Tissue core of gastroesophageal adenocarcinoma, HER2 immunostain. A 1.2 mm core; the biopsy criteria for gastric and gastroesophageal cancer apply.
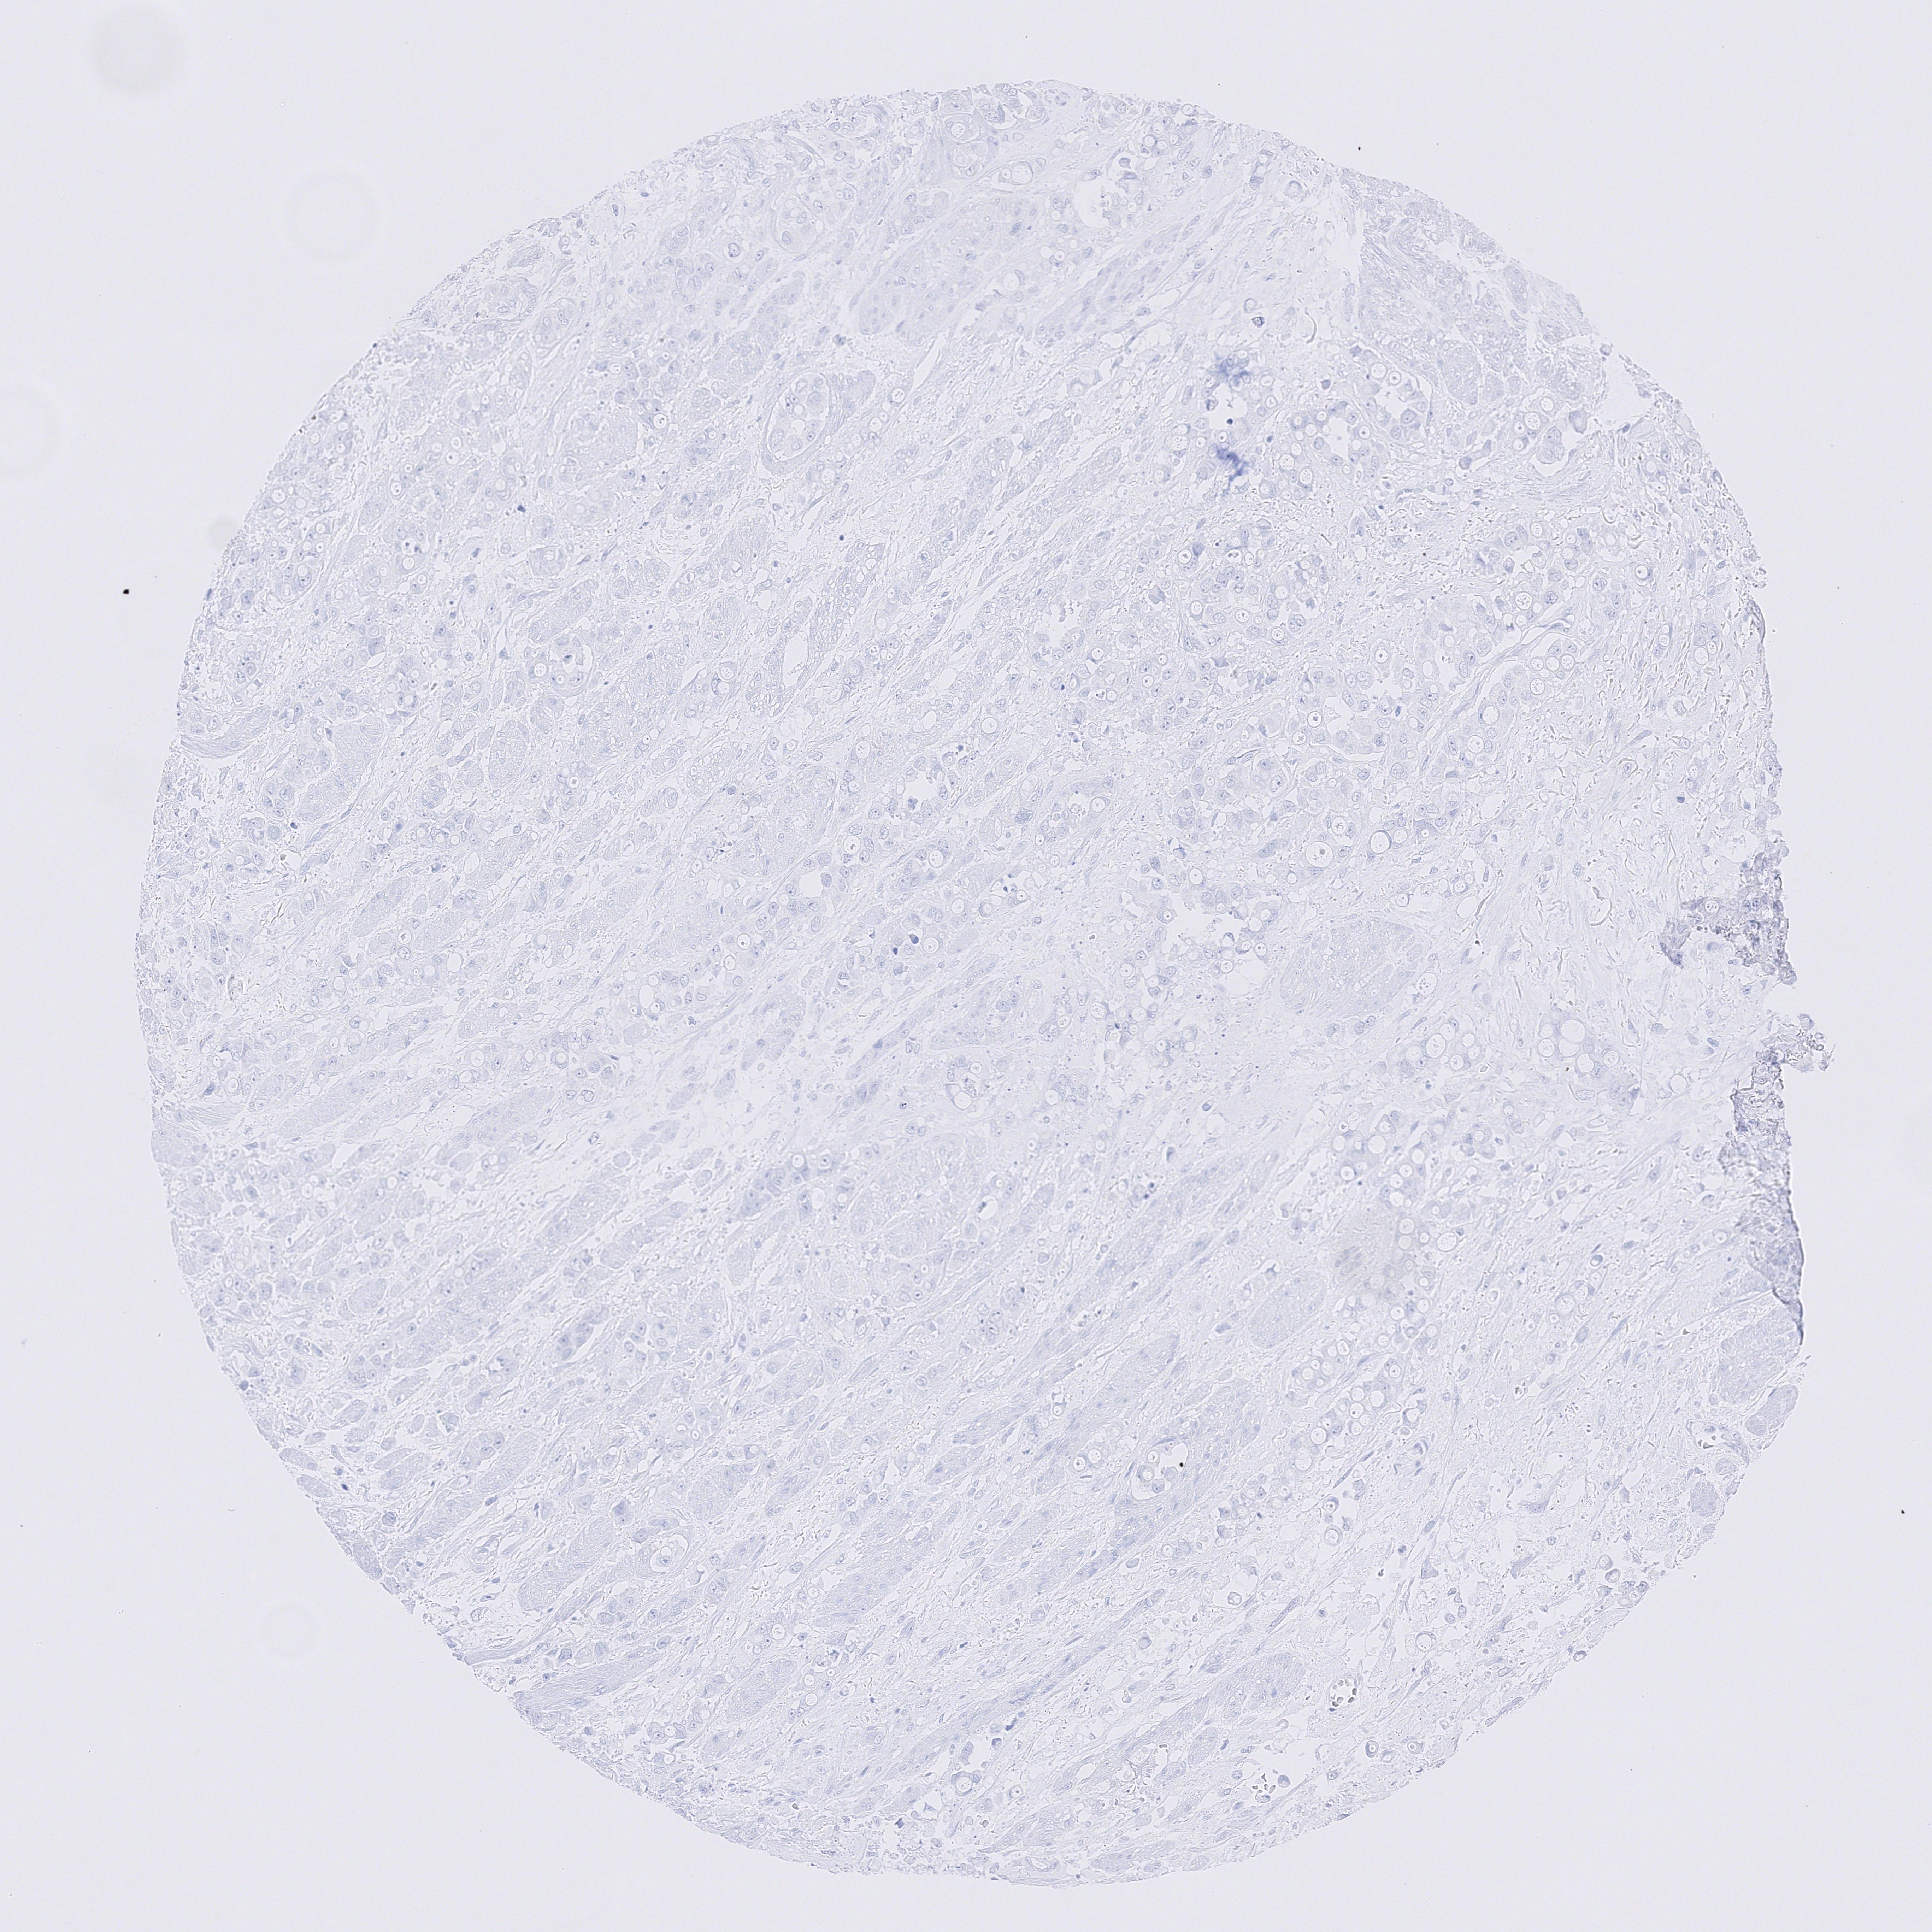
Negative for HER2 by immunohistochemistry (score 0).